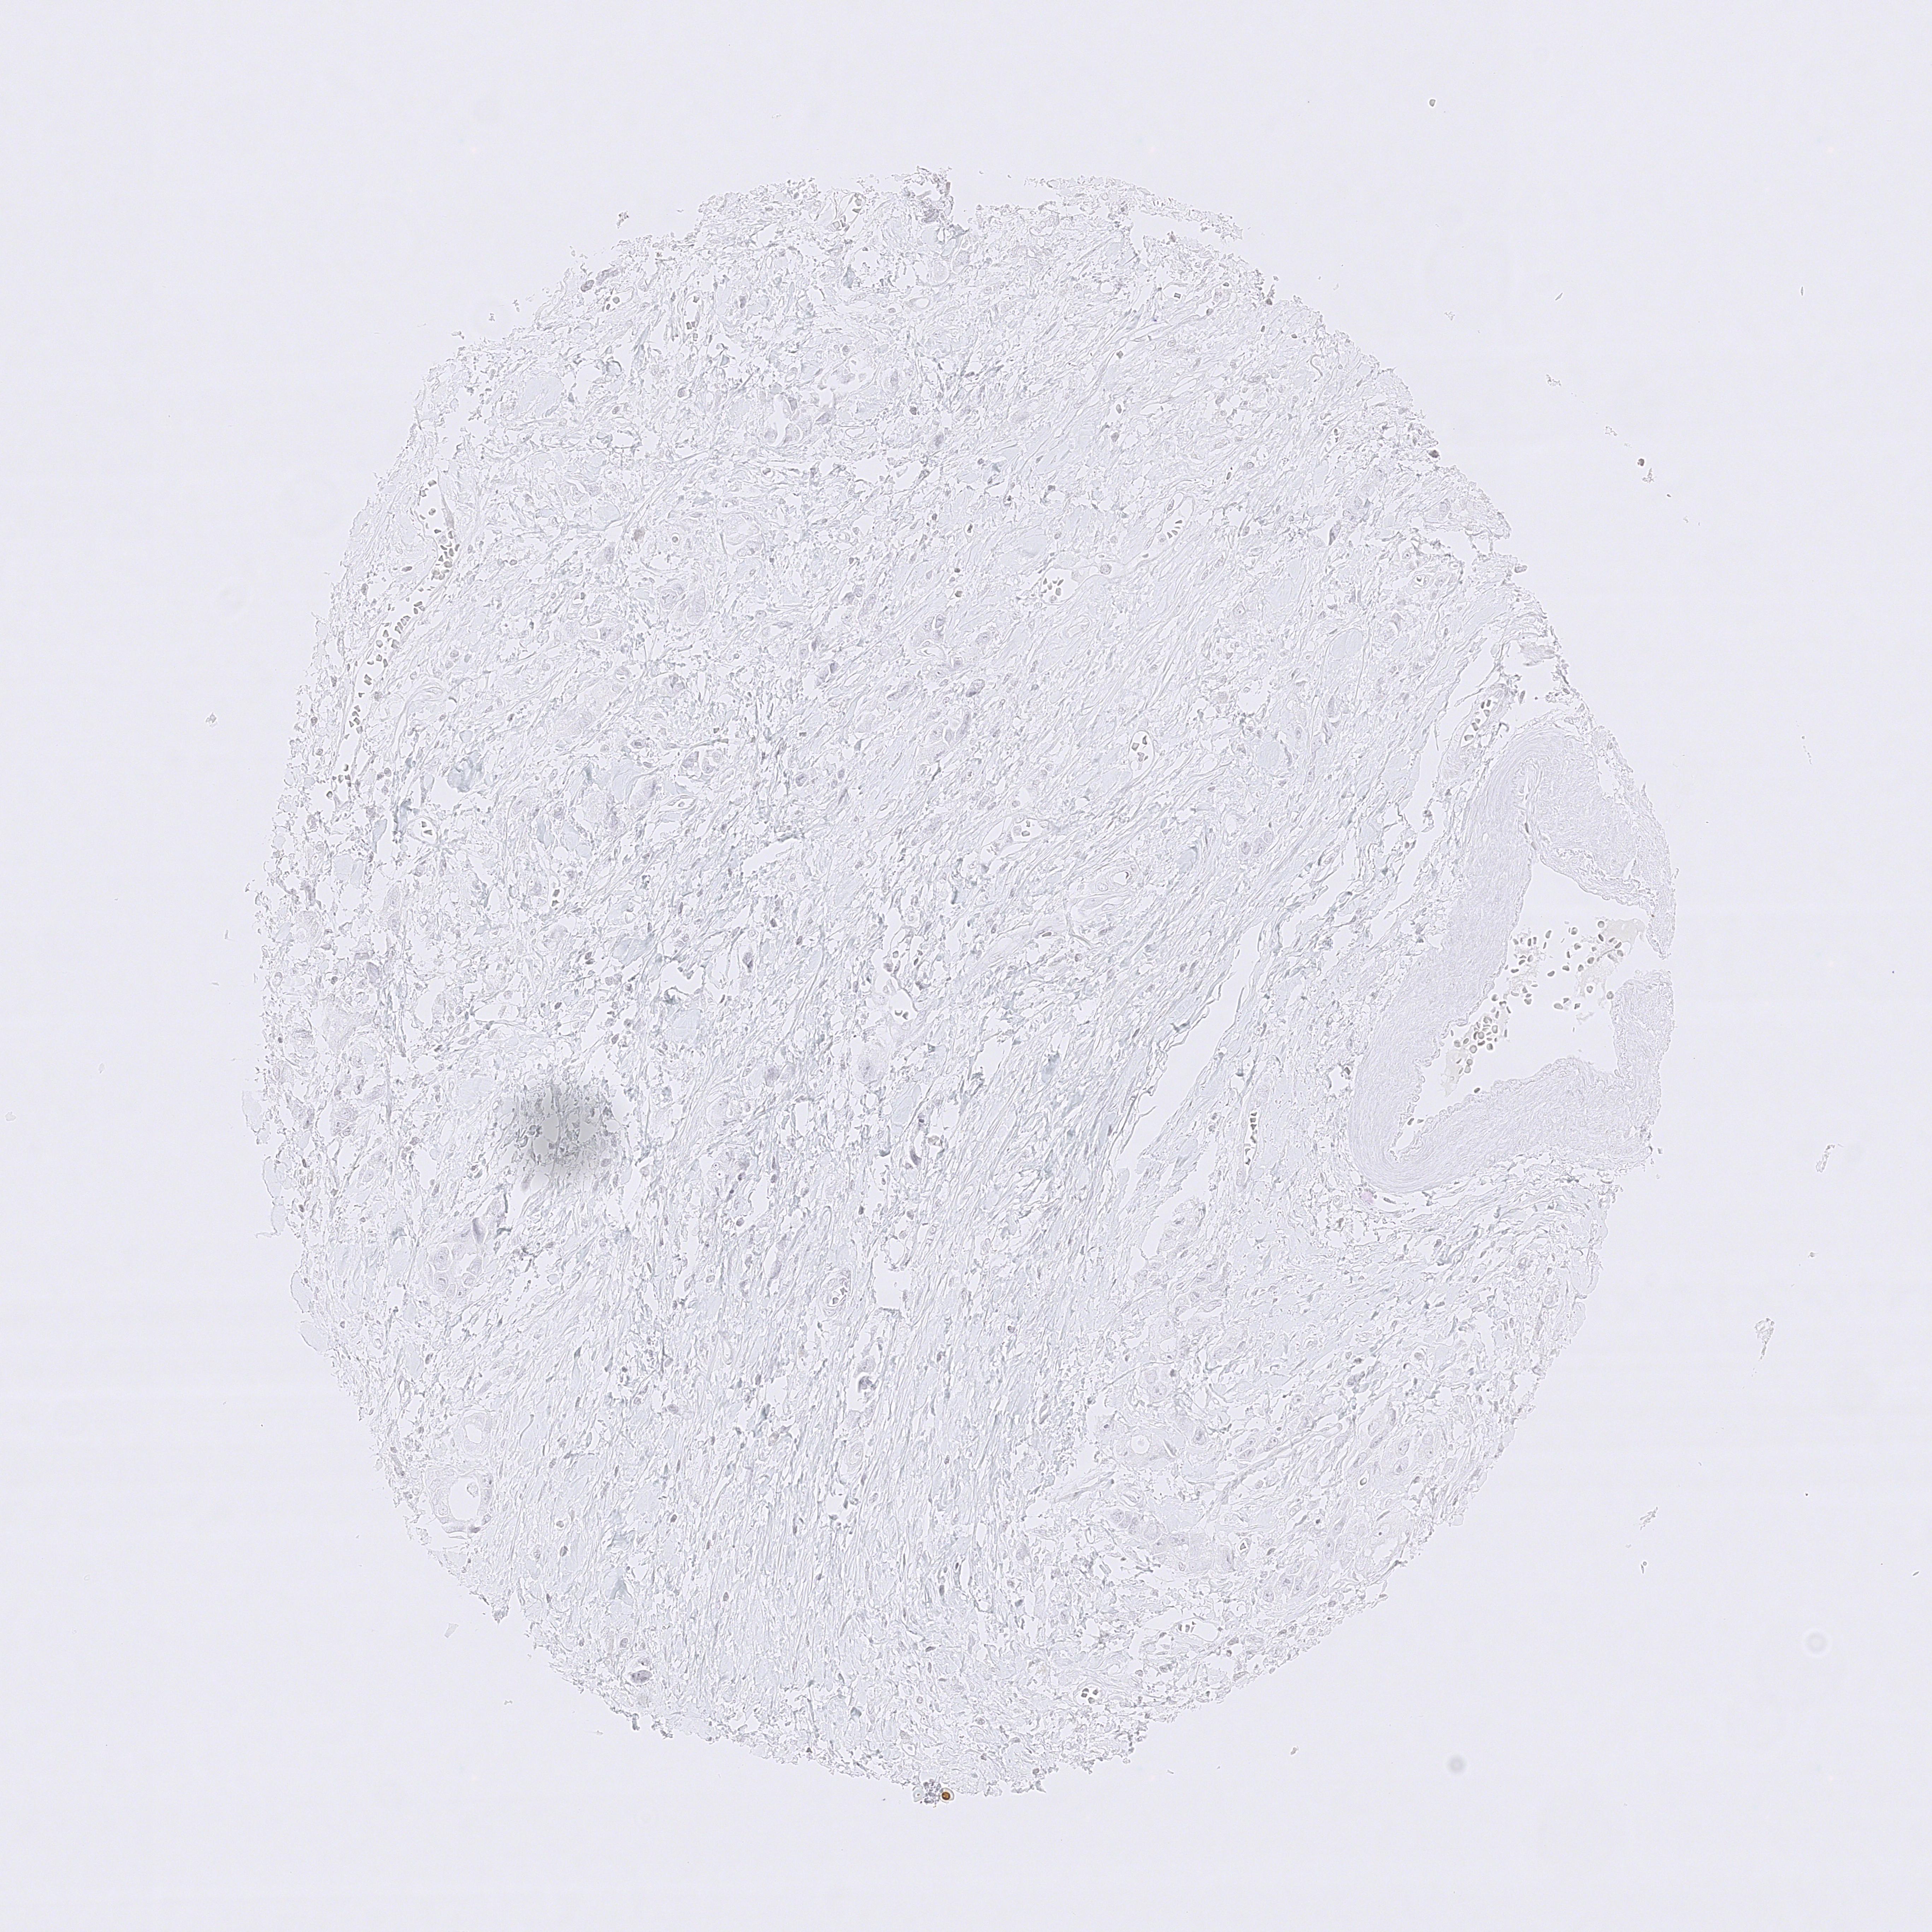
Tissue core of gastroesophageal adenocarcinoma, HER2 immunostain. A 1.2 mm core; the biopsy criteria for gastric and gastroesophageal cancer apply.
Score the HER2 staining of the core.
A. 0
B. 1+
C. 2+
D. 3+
A. 0